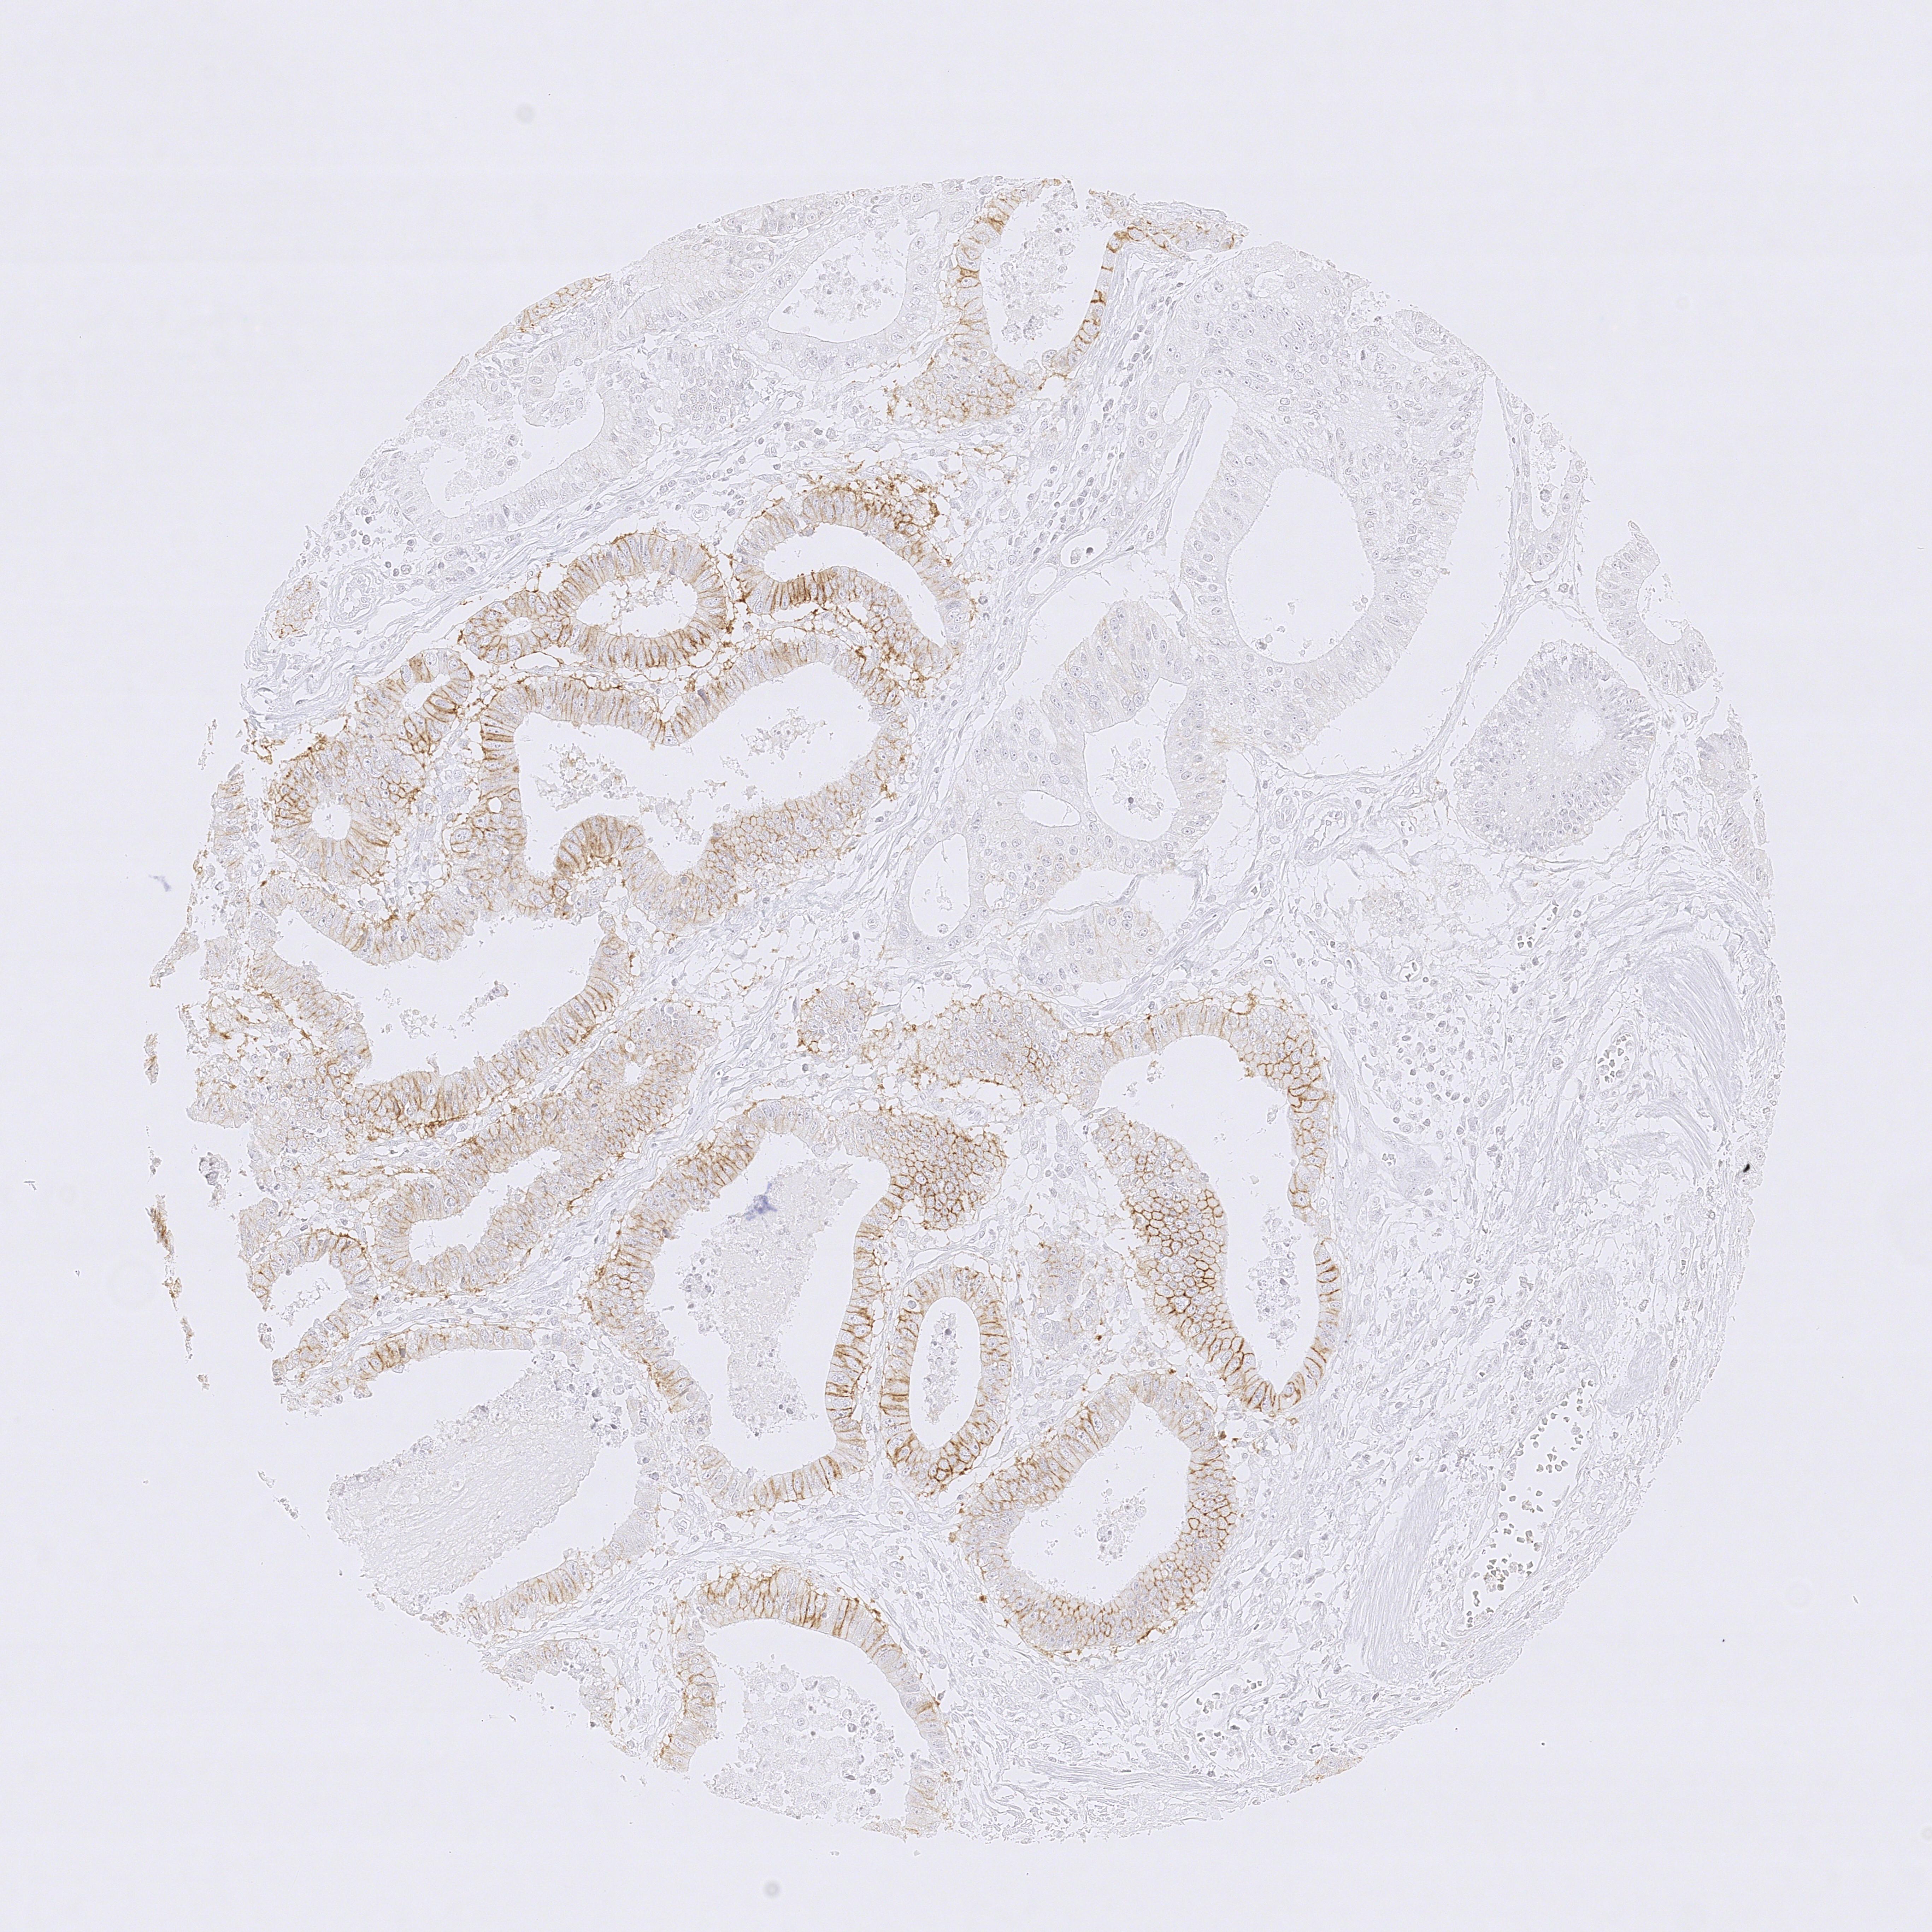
Gastroesophageal adenocarcinoma stained for HER2.
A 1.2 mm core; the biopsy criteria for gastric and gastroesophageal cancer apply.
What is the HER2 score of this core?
Score 2+, which is equivocal.
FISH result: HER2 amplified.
IHC 2+ with this result gives a final HER2 status of positive.